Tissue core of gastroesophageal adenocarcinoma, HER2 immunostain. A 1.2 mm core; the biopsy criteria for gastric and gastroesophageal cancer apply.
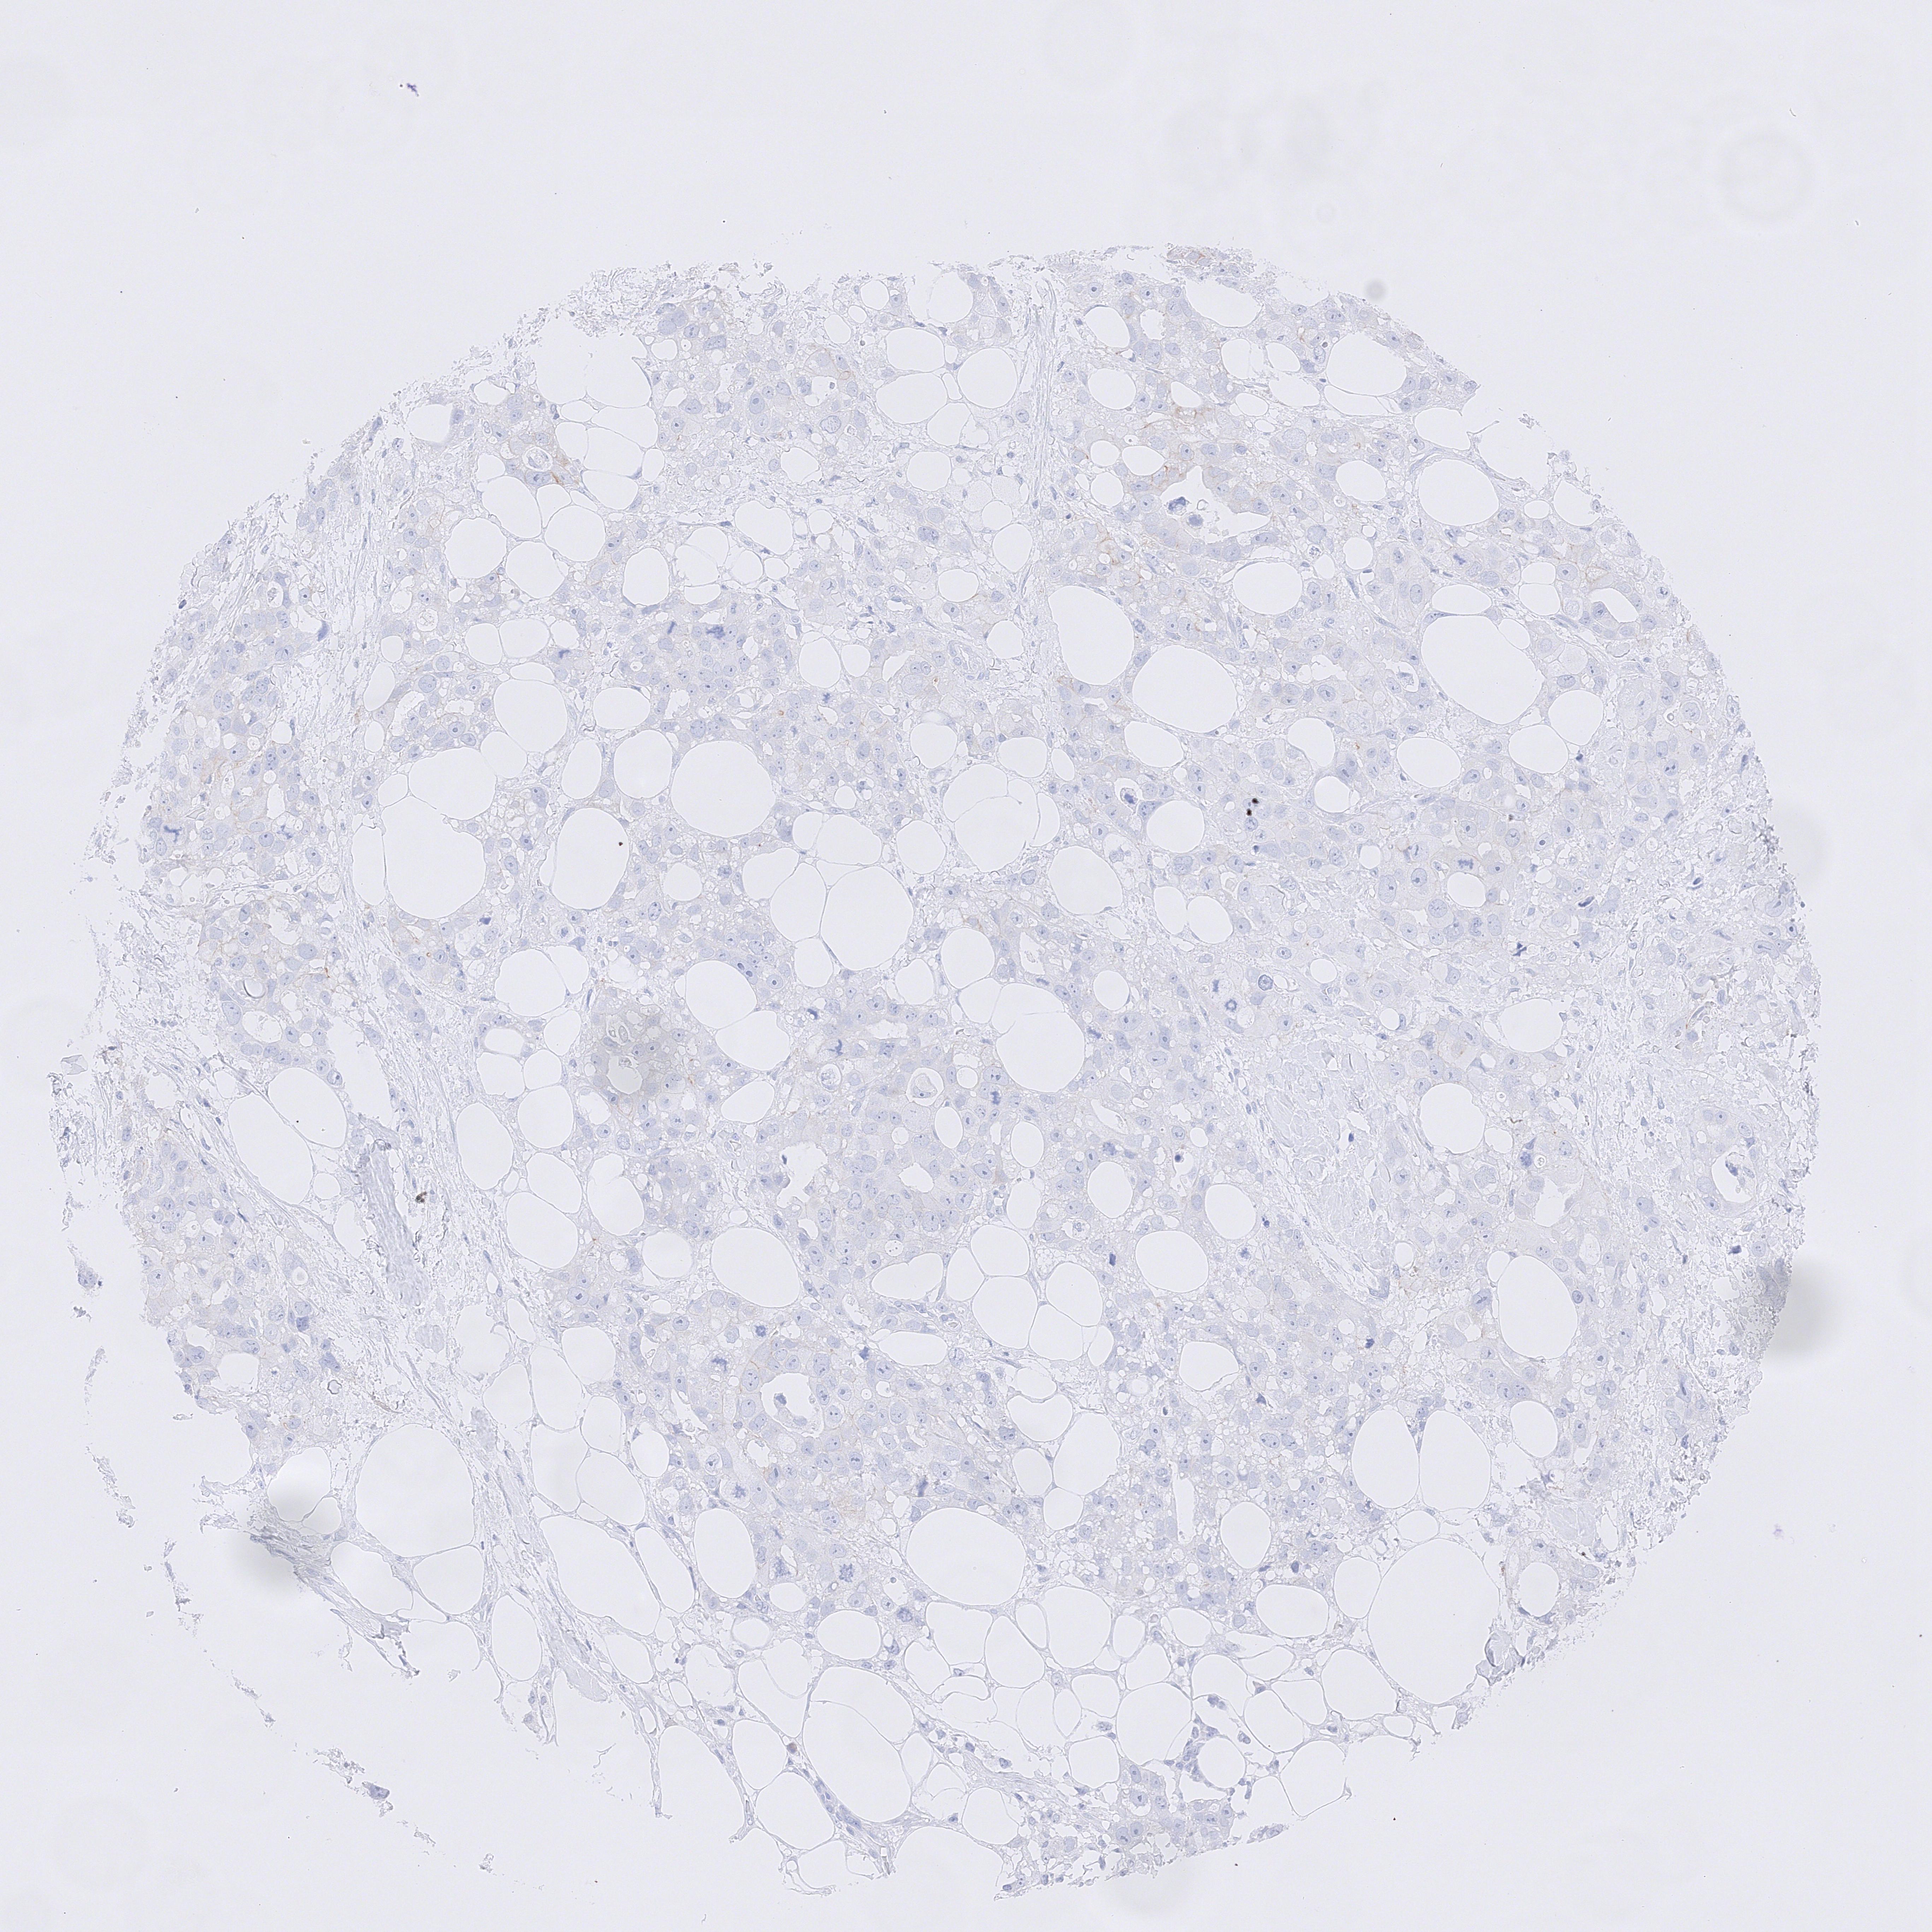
HER2 status: negative